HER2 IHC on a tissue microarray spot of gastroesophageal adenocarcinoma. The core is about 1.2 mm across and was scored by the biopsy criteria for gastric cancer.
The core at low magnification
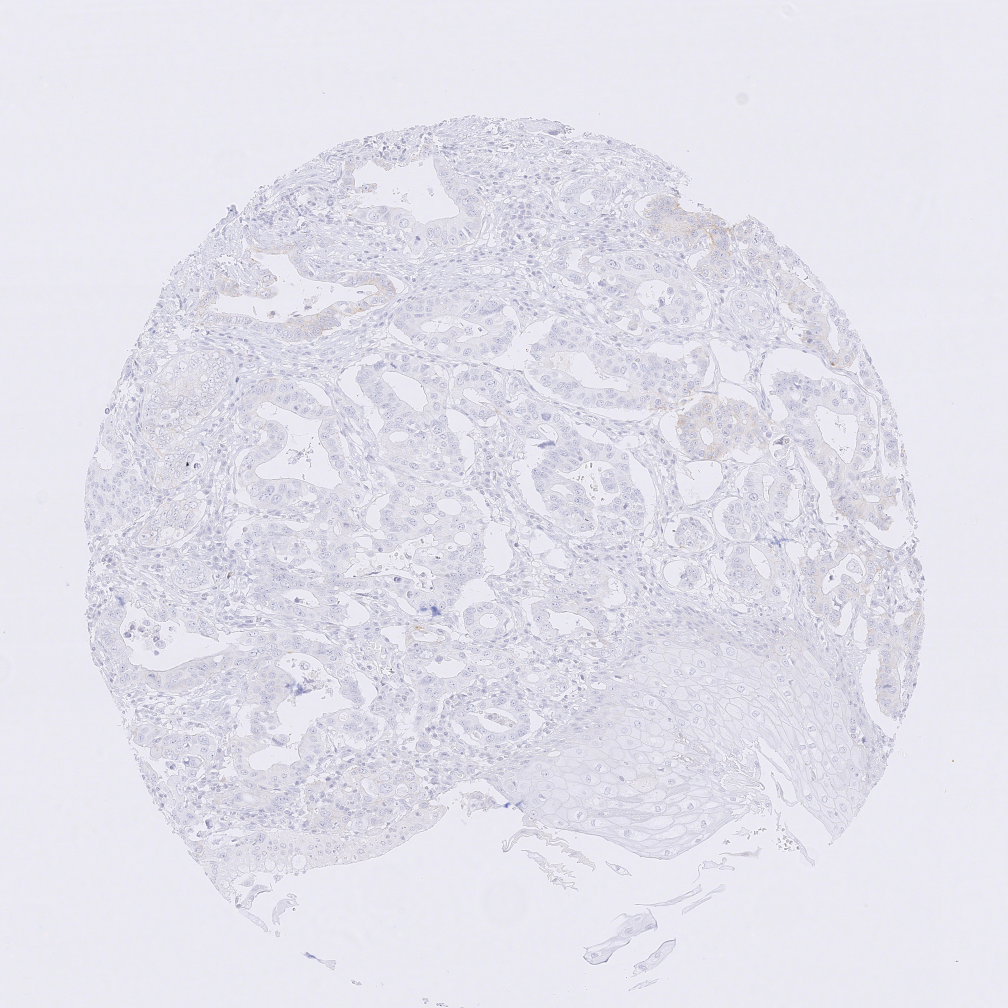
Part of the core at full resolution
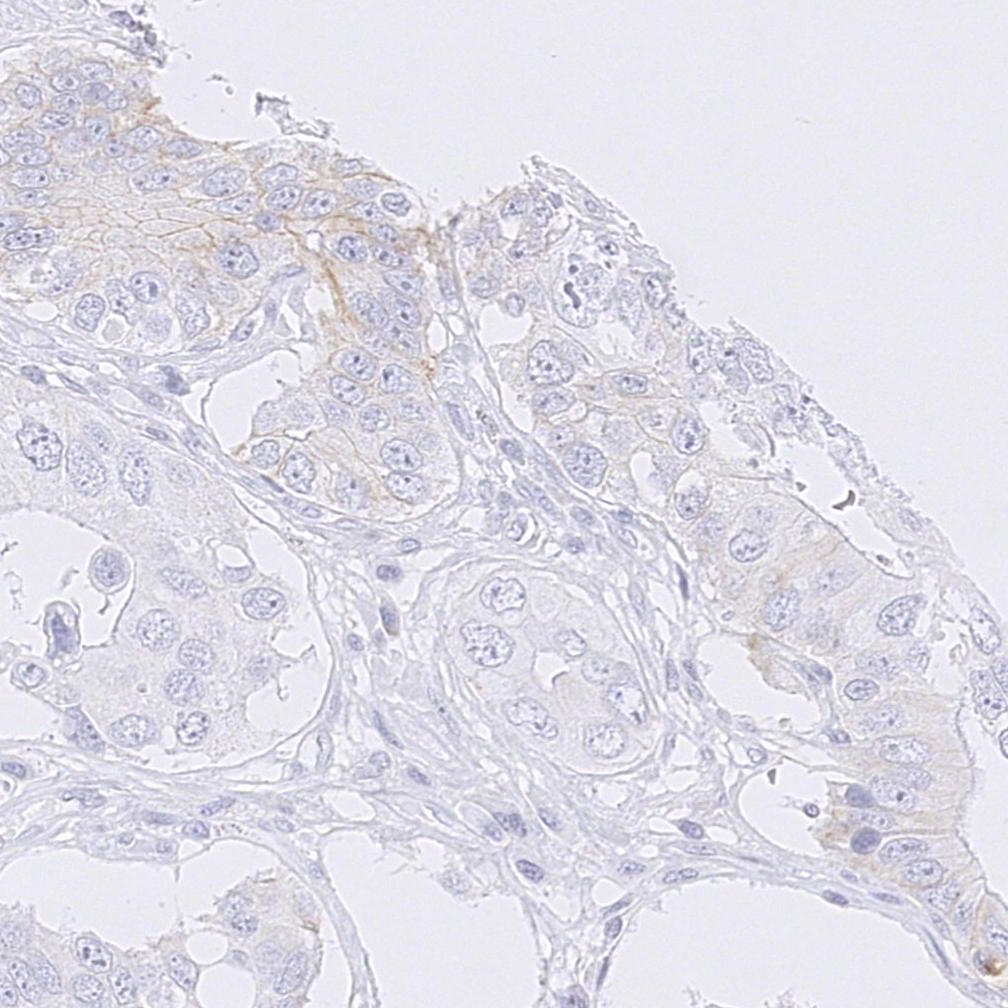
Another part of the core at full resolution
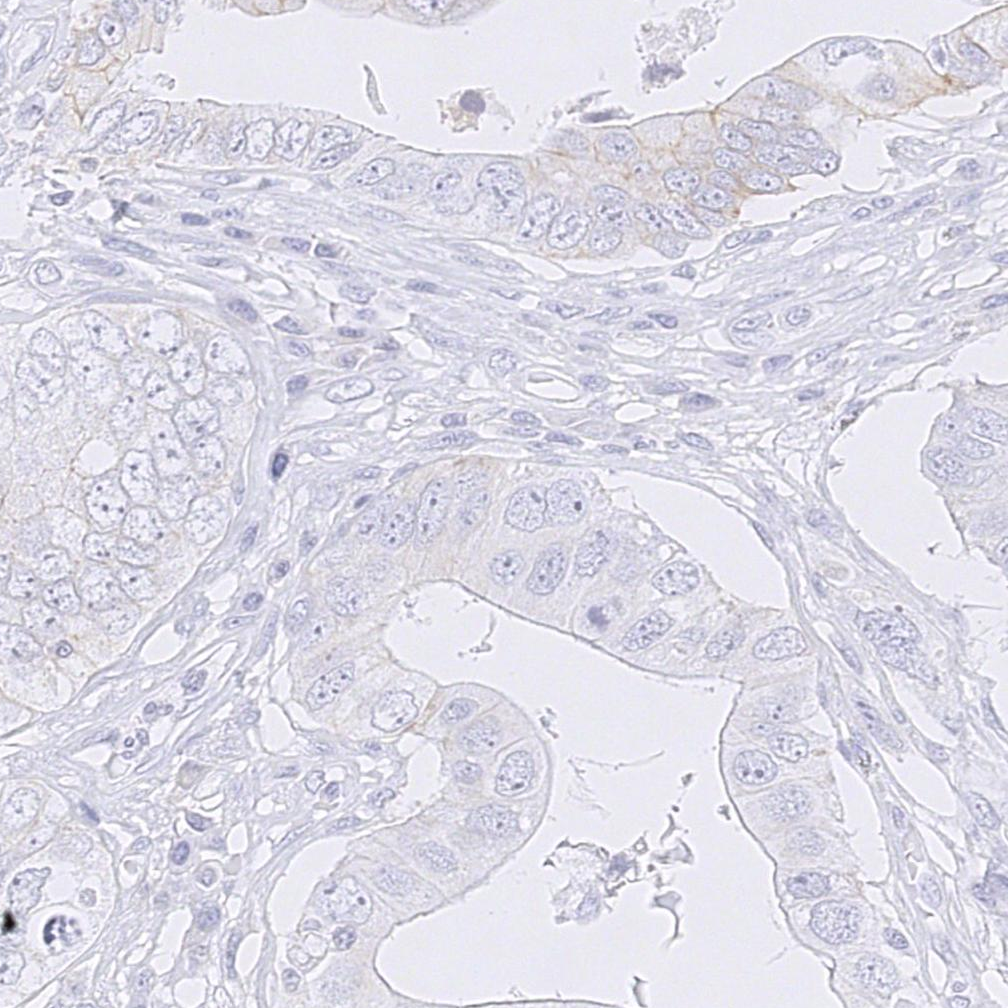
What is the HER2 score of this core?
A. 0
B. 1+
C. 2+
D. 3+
A. 0